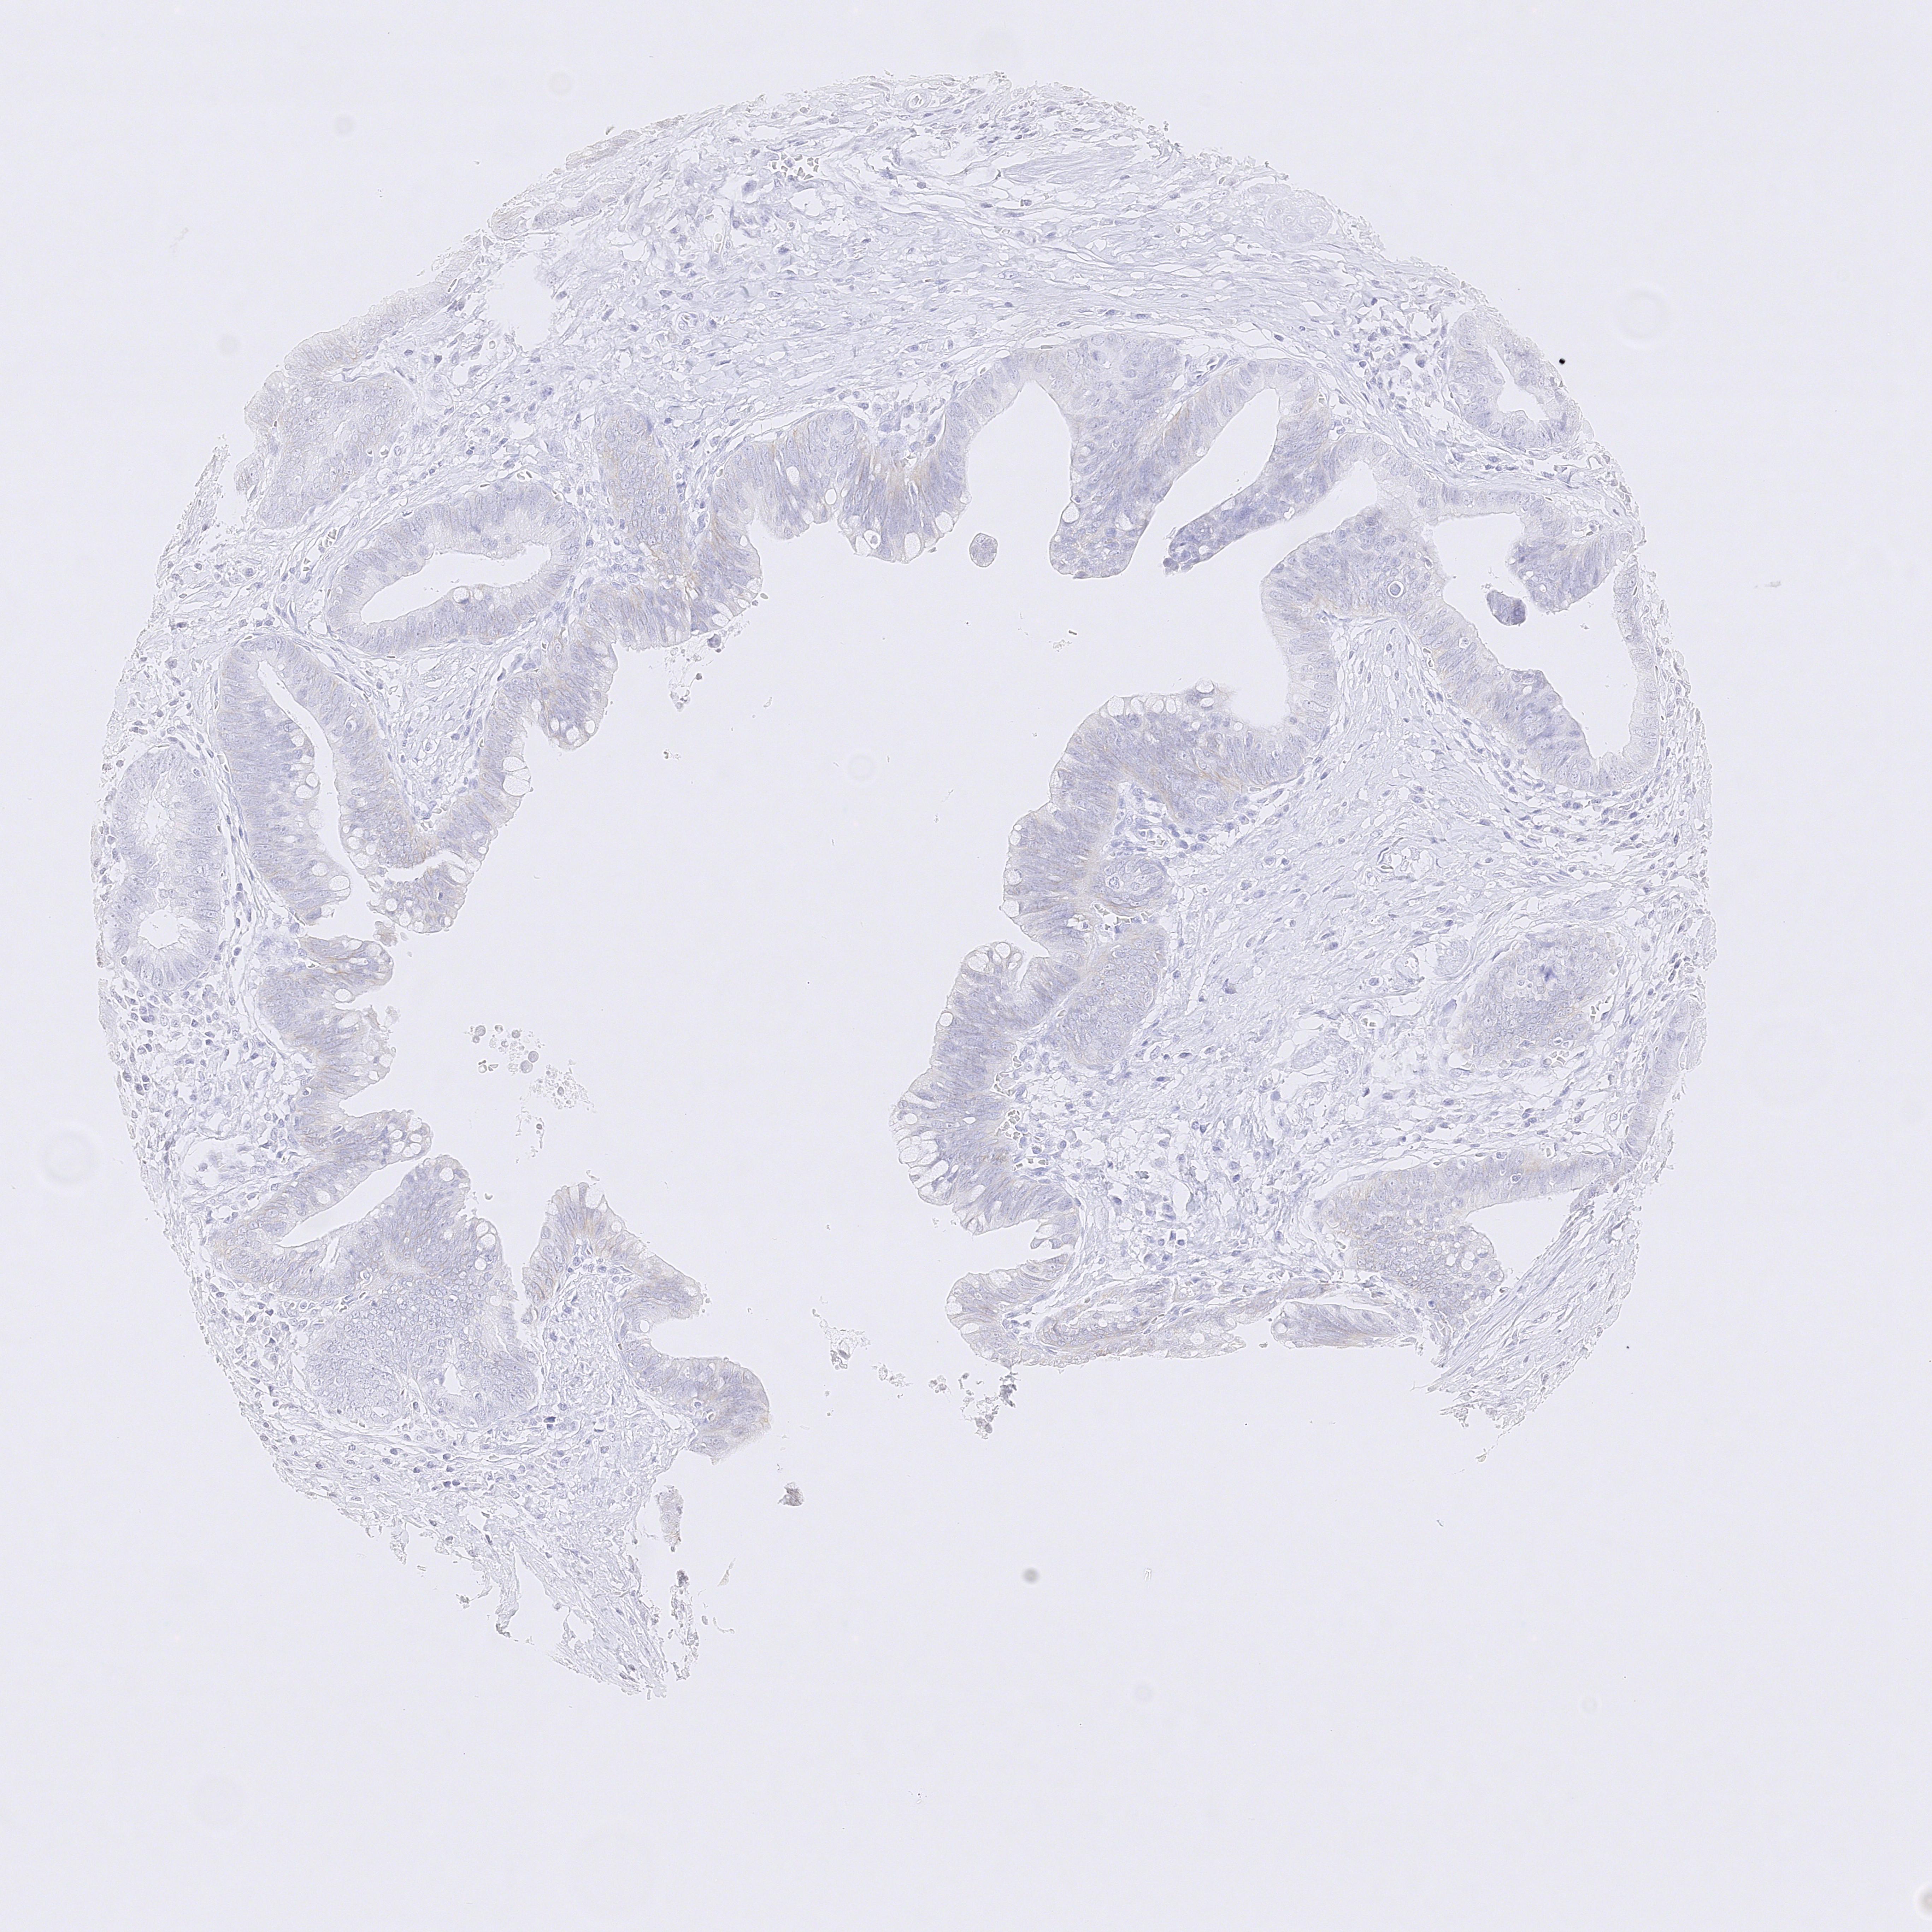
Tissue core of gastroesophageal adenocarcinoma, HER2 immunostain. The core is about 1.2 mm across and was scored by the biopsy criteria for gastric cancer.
IHC score 0, defined as no group of 5 or more tumor cells with membrane staining. The result is negative.